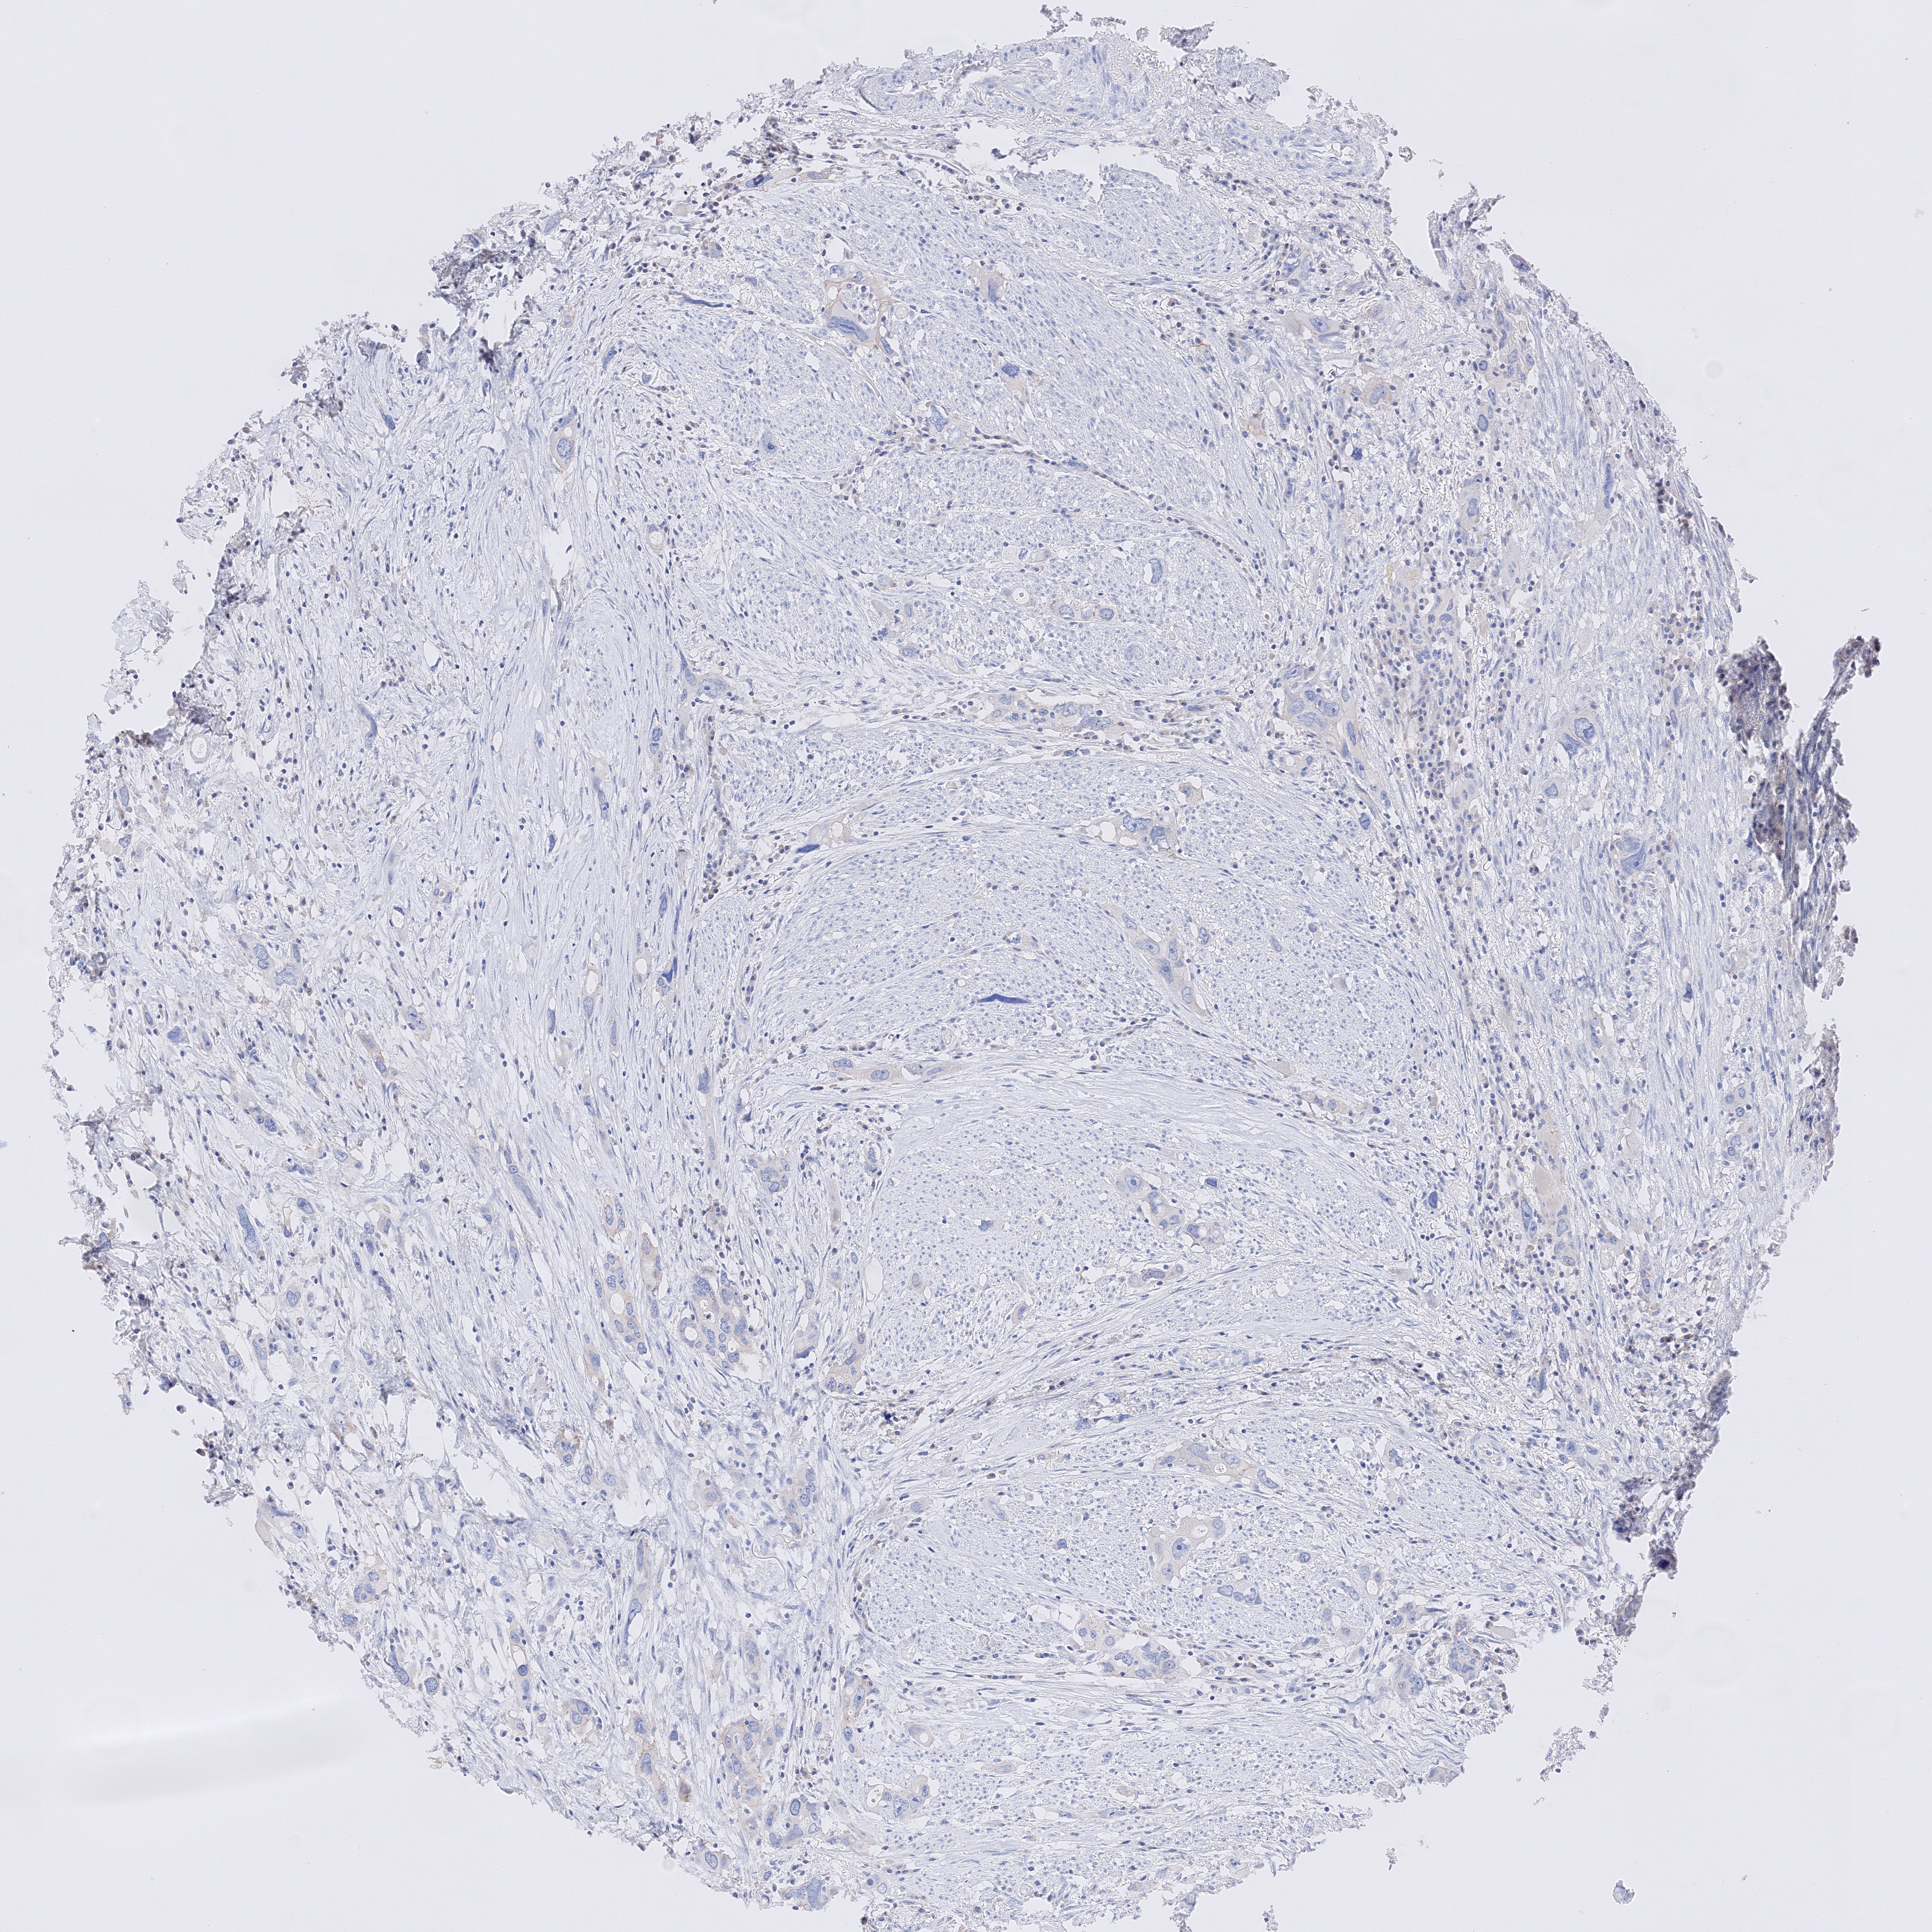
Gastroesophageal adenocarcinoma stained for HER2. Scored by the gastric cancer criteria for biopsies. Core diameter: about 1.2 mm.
This core's HER2 status is negative.